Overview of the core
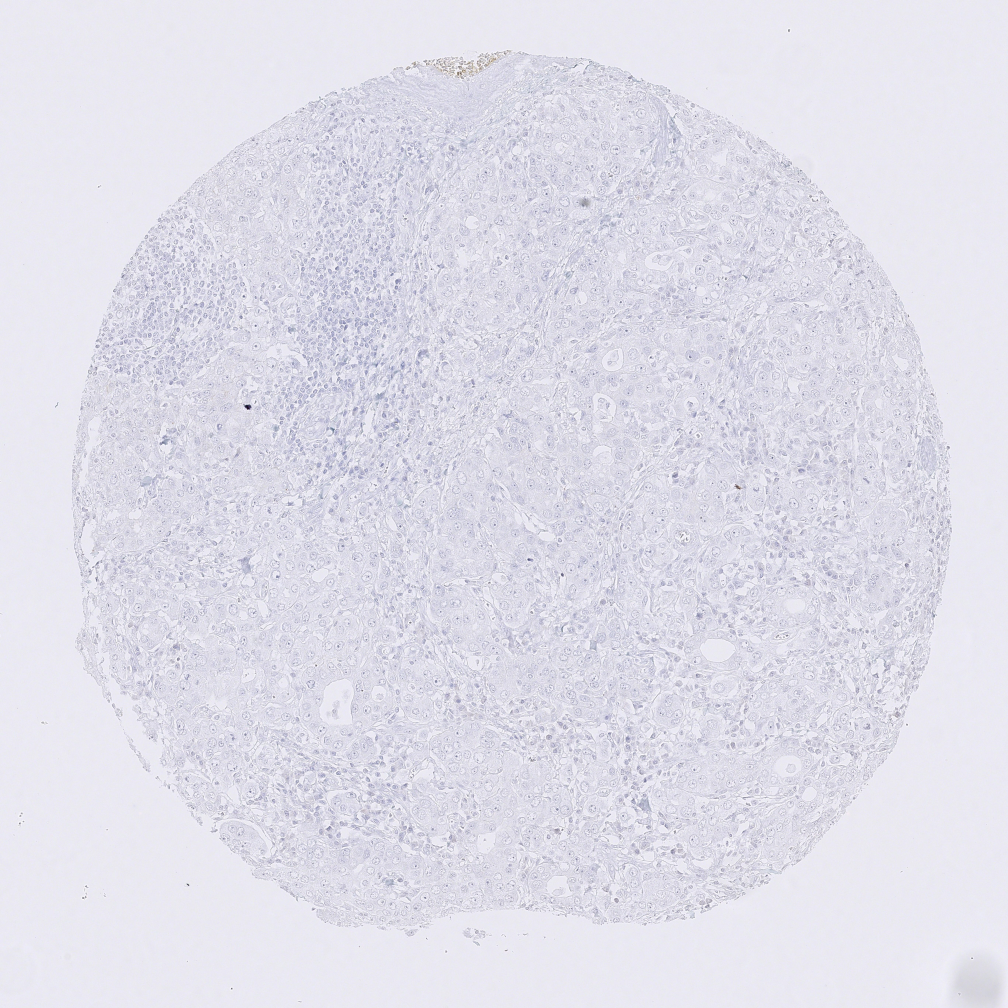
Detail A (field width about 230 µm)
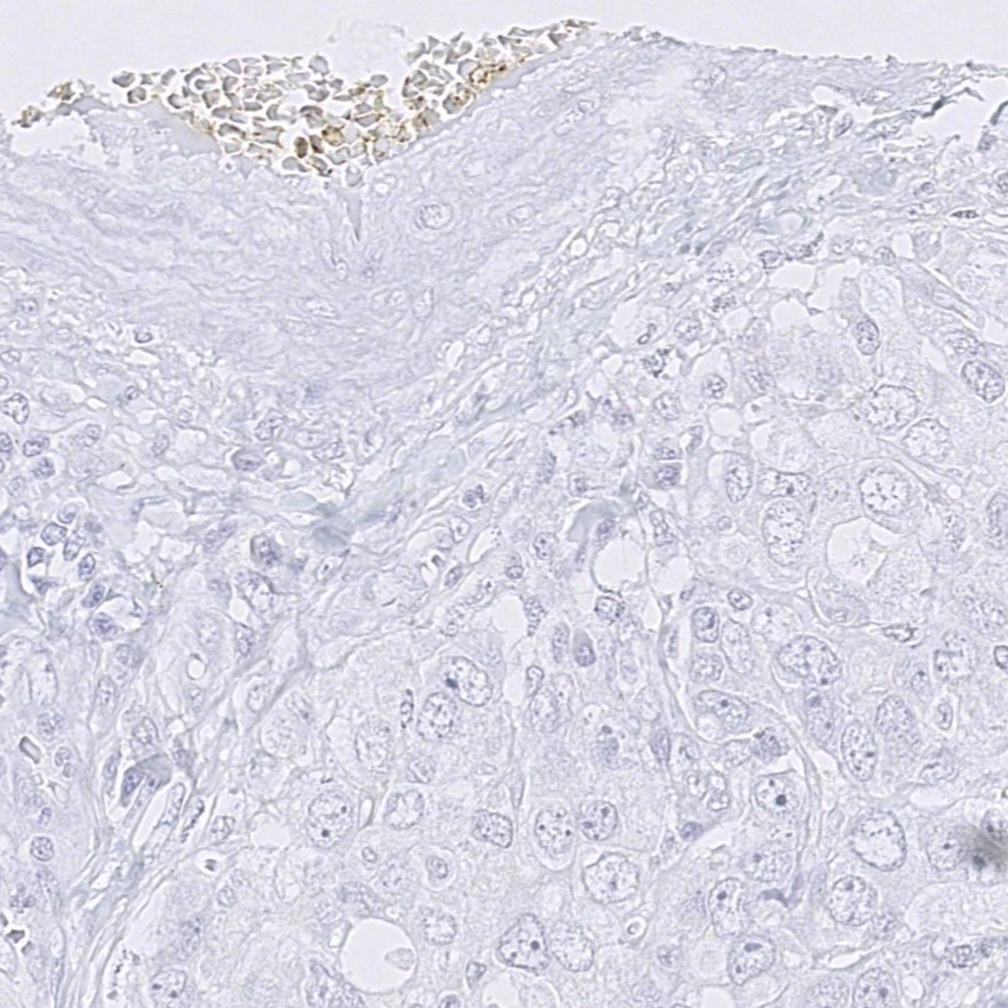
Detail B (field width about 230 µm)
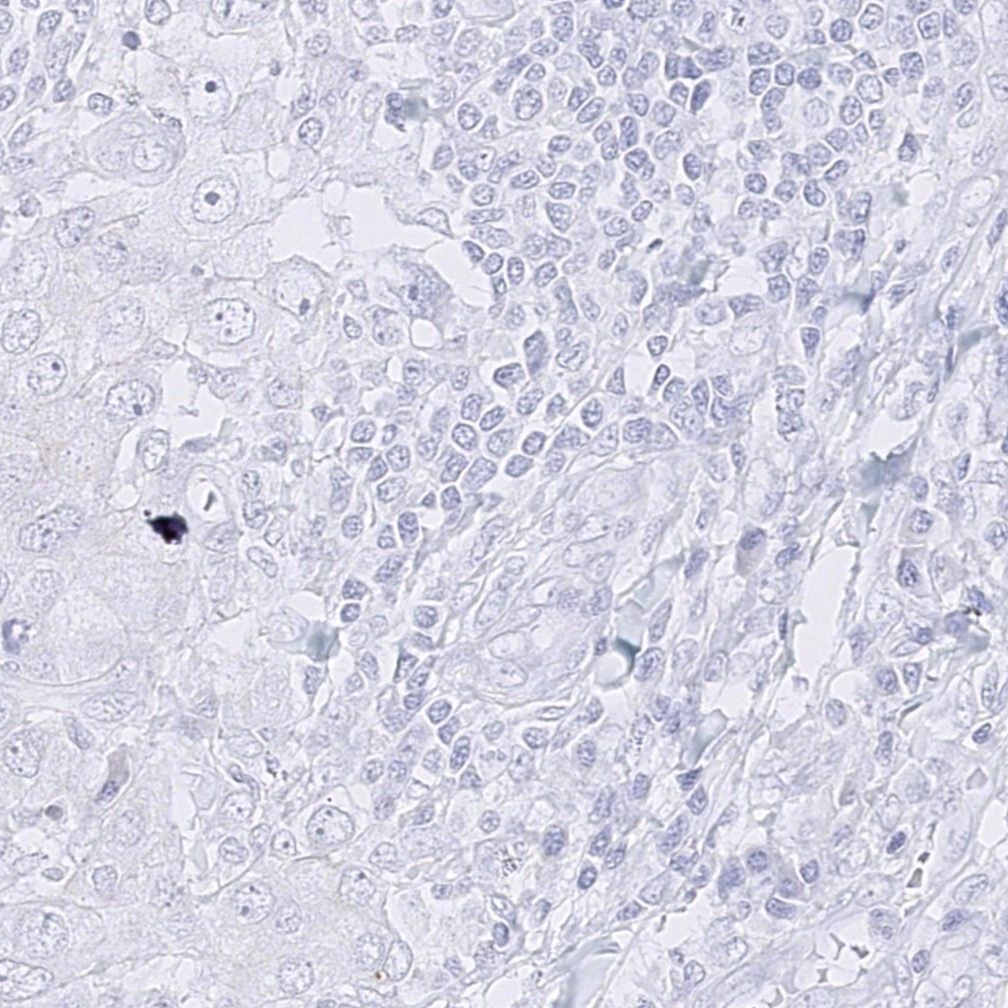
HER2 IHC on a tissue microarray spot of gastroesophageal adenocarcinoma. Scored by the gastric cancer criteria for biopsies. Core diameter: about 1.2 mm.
Negative for HER2 by immunohistochemistry (score 0).